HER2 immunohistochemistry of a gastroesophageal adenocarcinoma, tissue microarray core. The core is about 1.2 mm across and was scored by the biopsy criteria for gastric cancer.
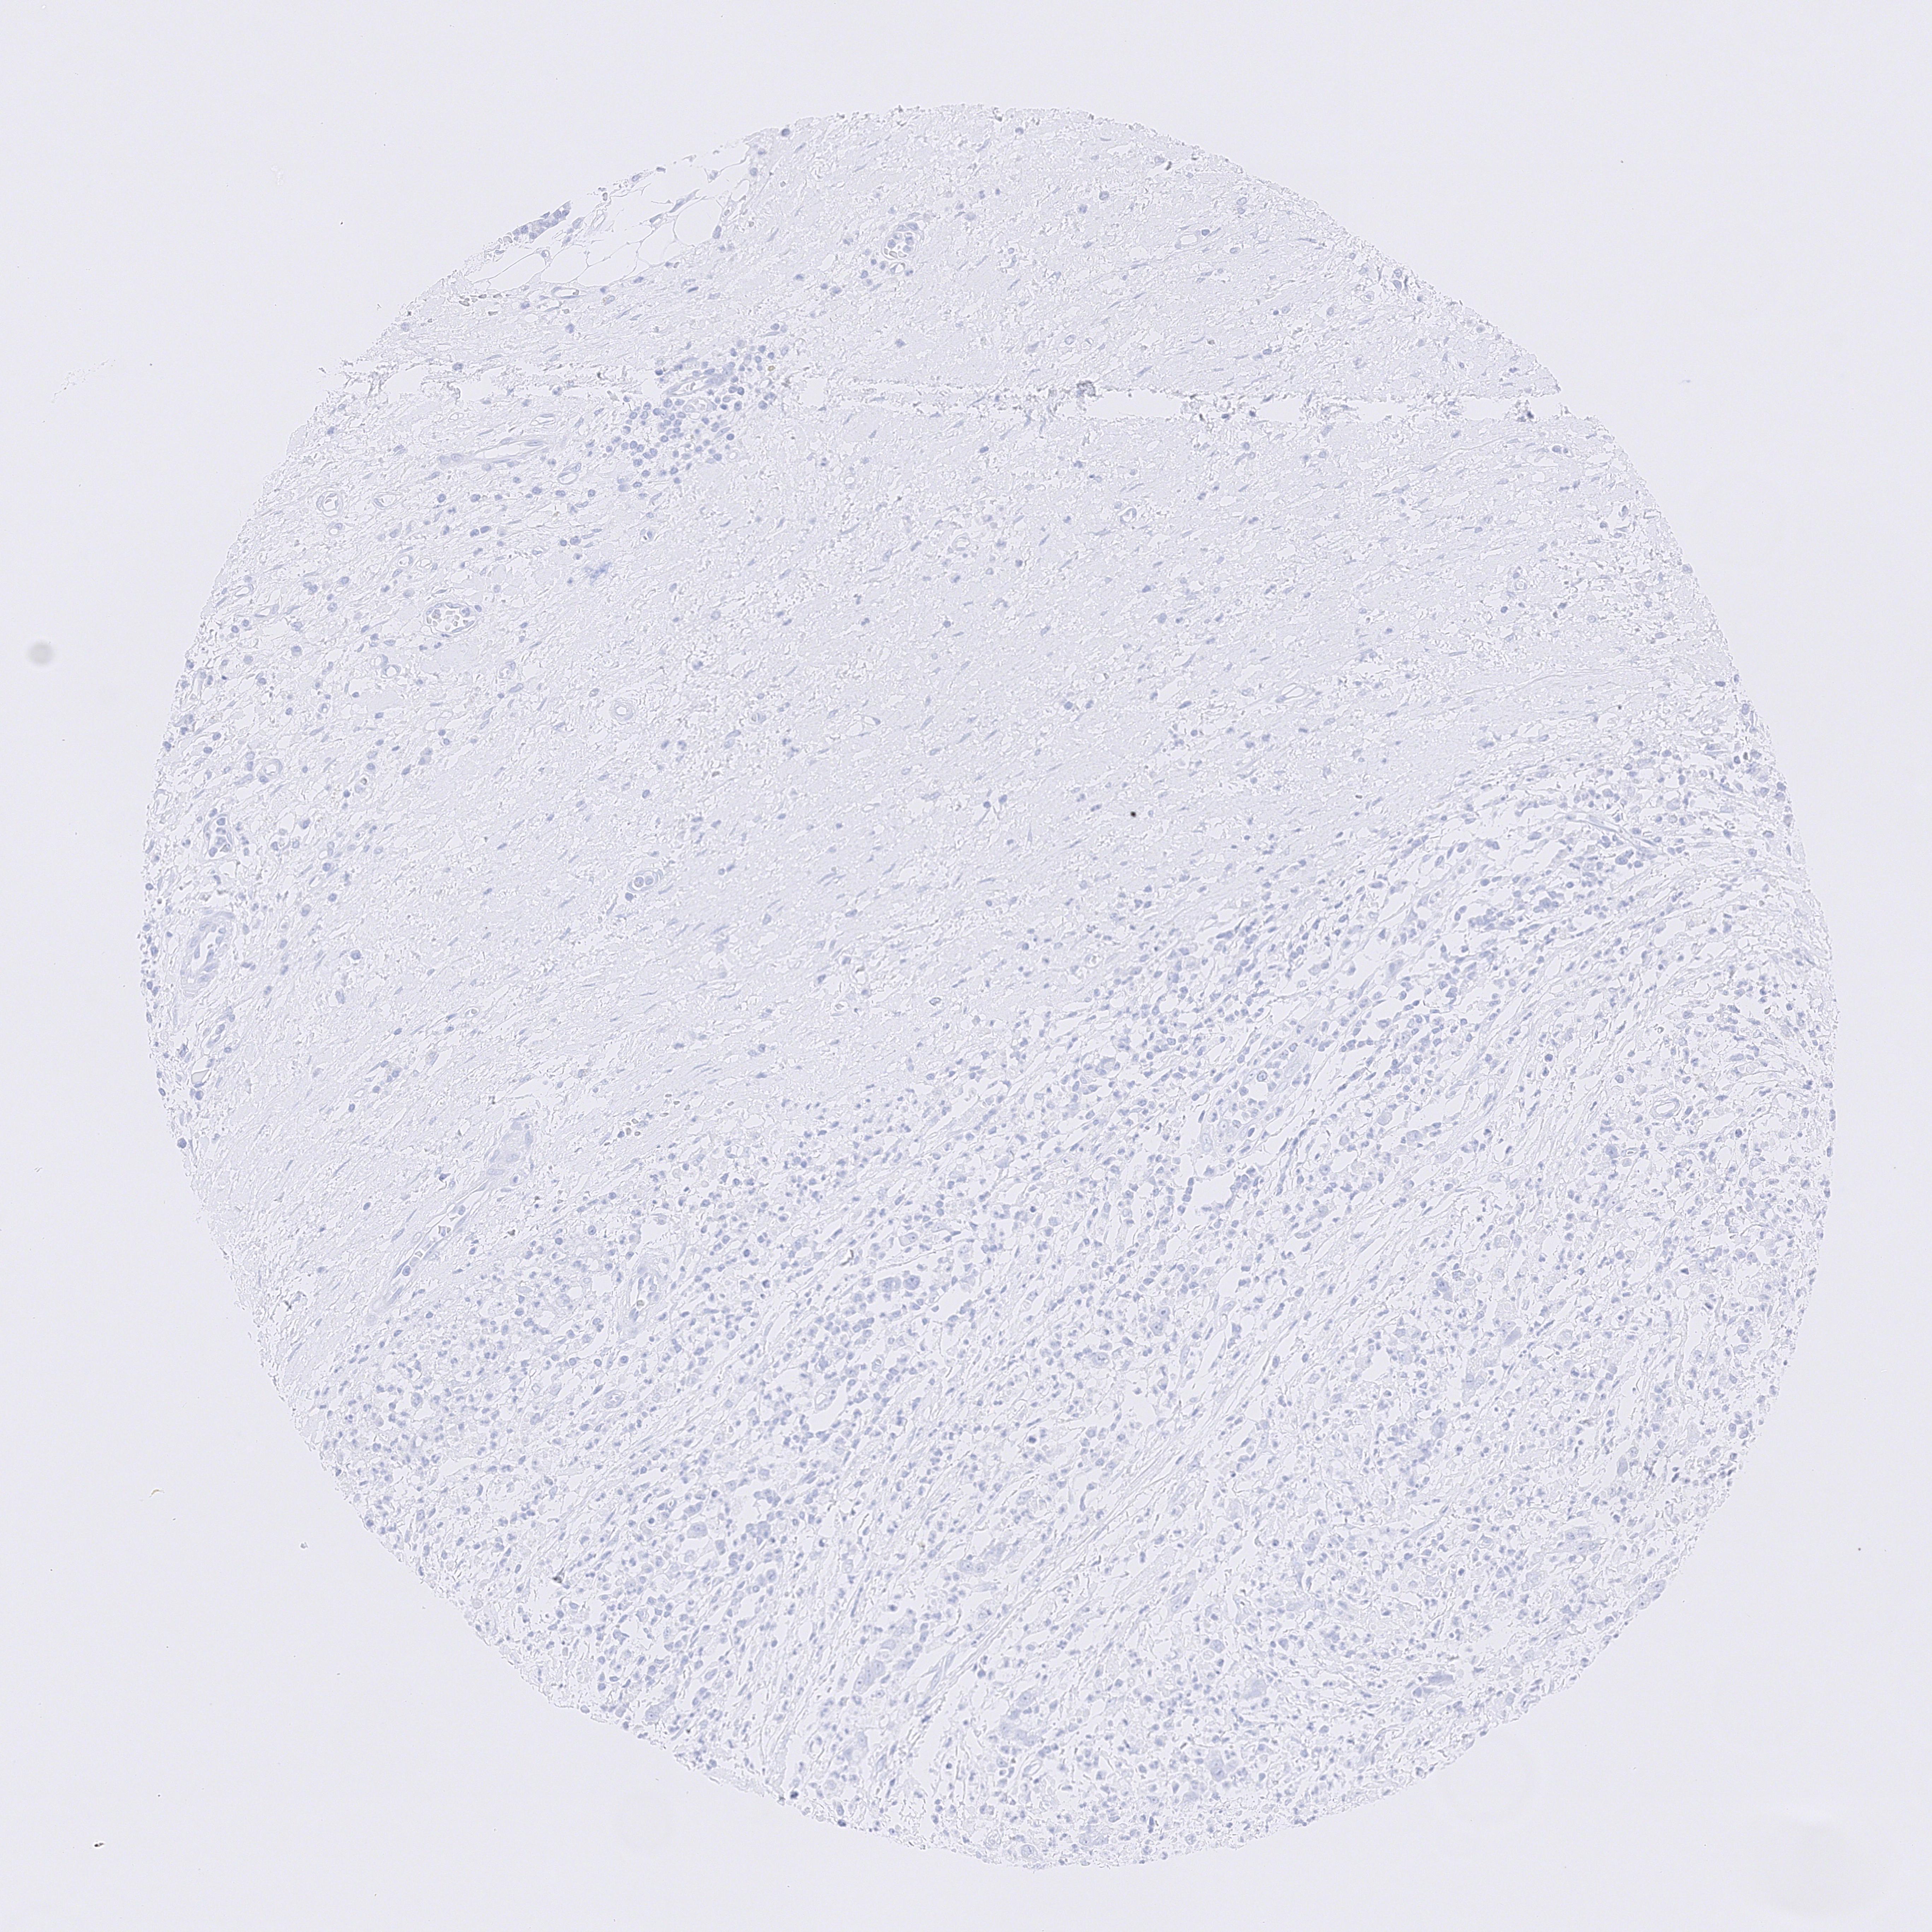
{"her2_score": "0", "interpretation": "negative"}